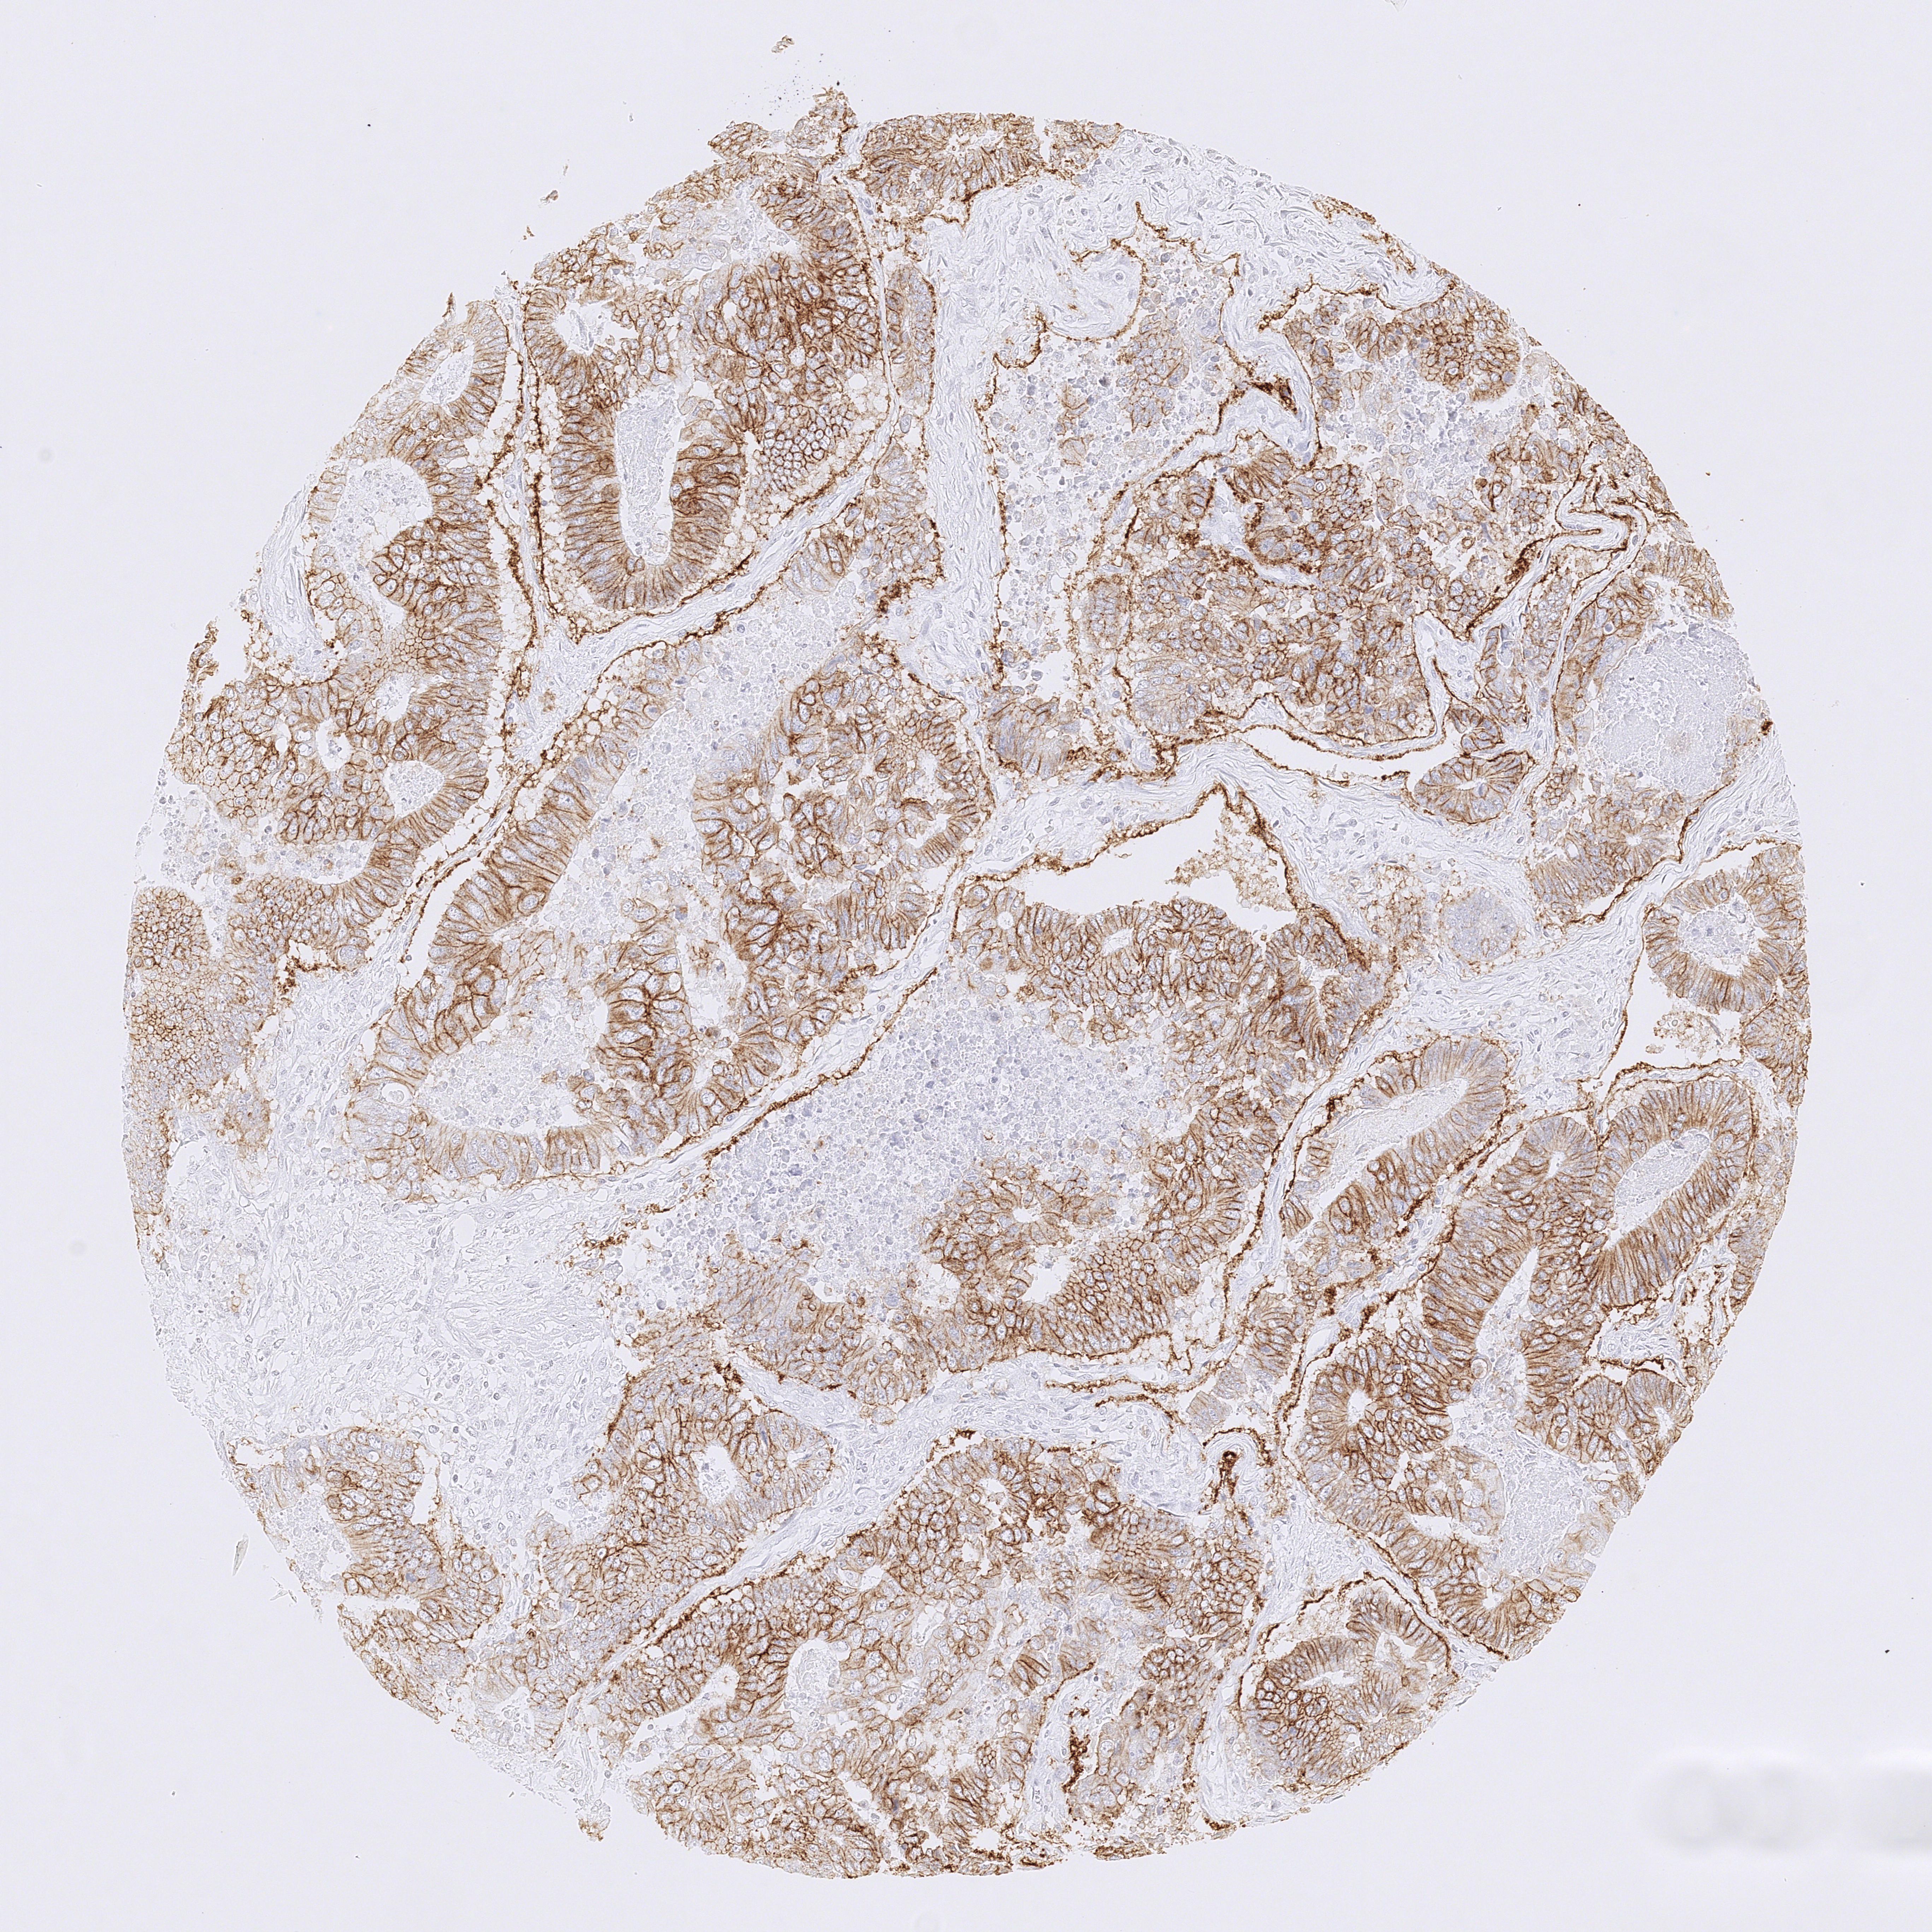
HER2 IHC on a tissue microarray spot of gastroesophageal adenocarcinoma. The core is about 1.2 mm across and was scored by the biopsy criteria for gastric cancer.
Score 3+, which is positive.